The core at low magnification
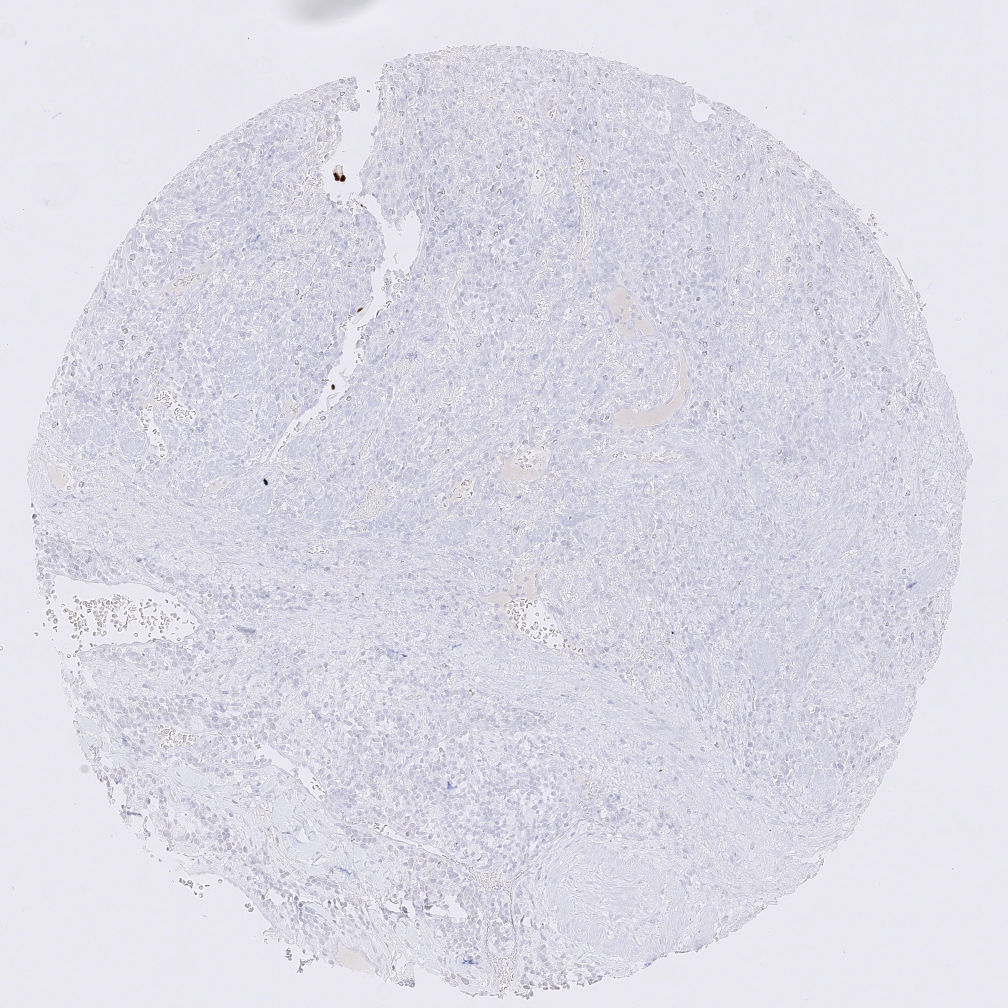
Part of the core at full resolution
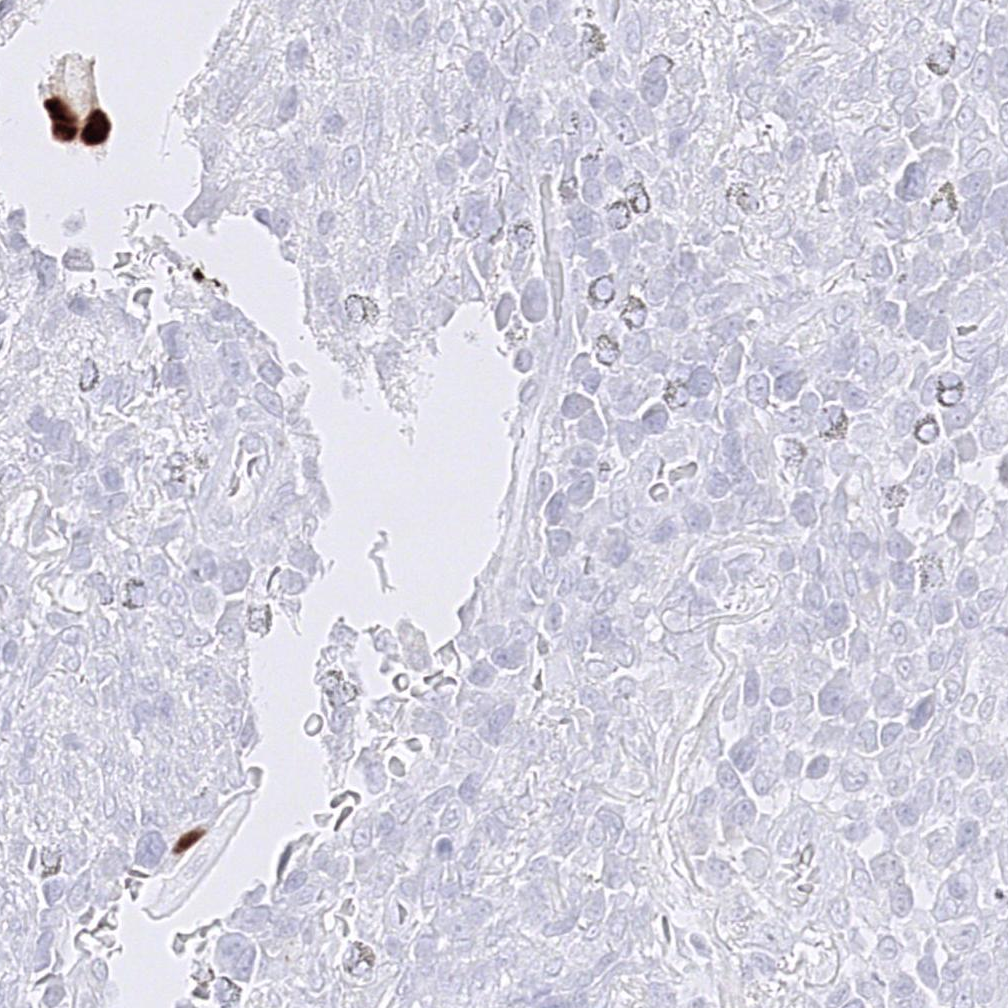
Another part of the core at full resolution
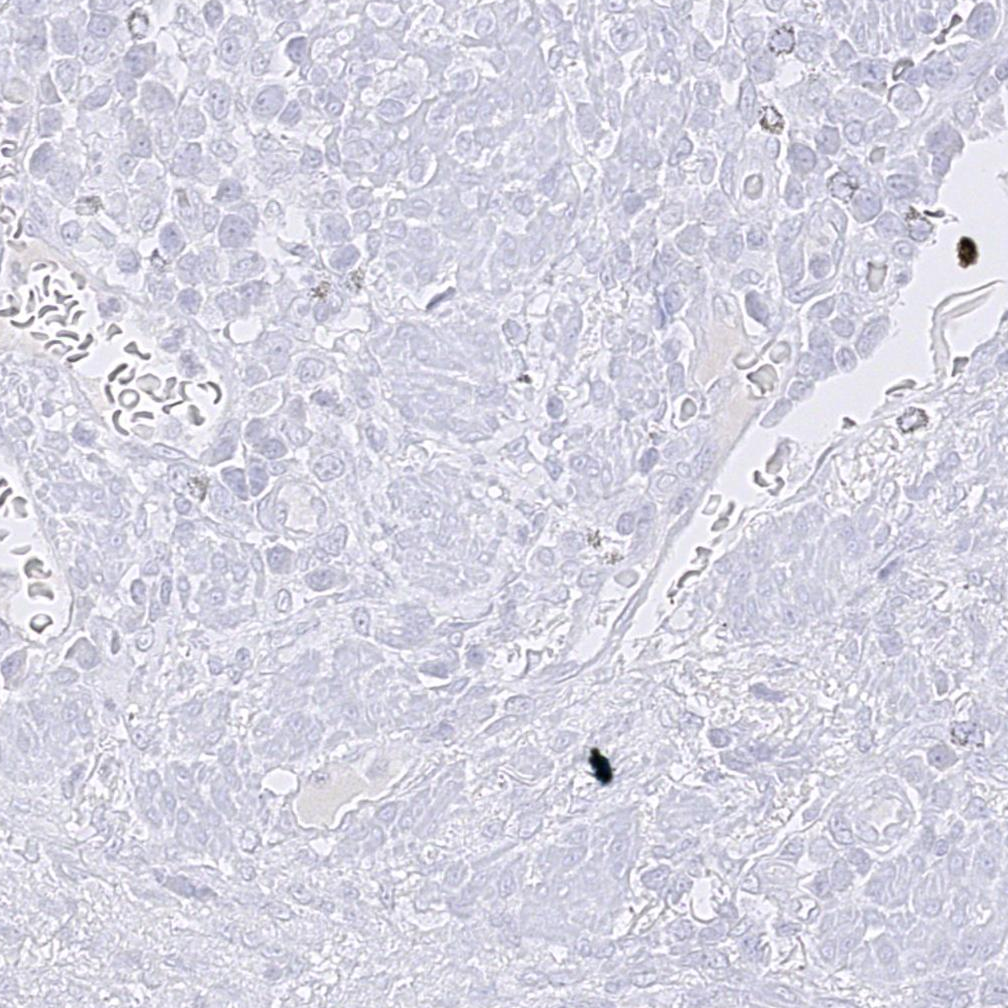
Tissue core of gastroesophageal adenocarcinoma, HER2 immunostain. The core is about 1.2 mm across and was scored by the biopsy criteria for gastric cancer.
HER2 score 0, defined as no membrane staining, or staining in fewer than 5 tumor cells. The result is negative.